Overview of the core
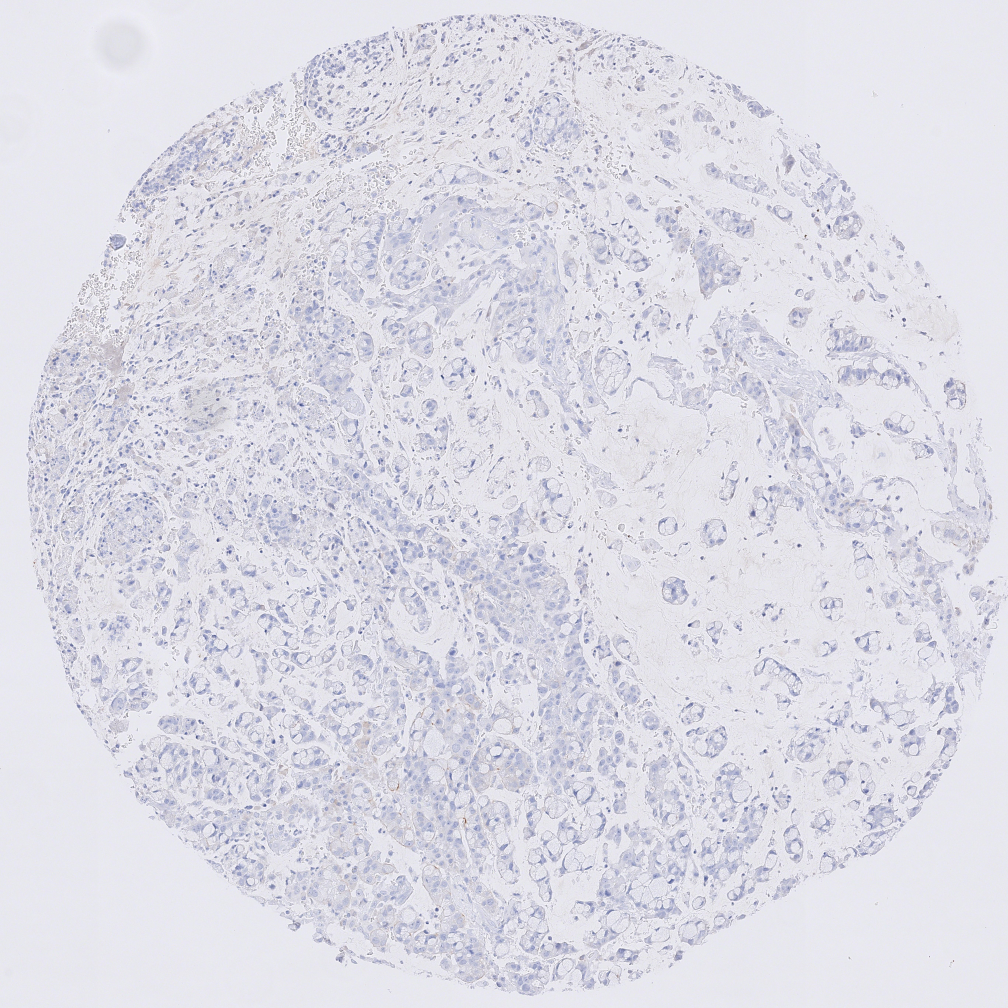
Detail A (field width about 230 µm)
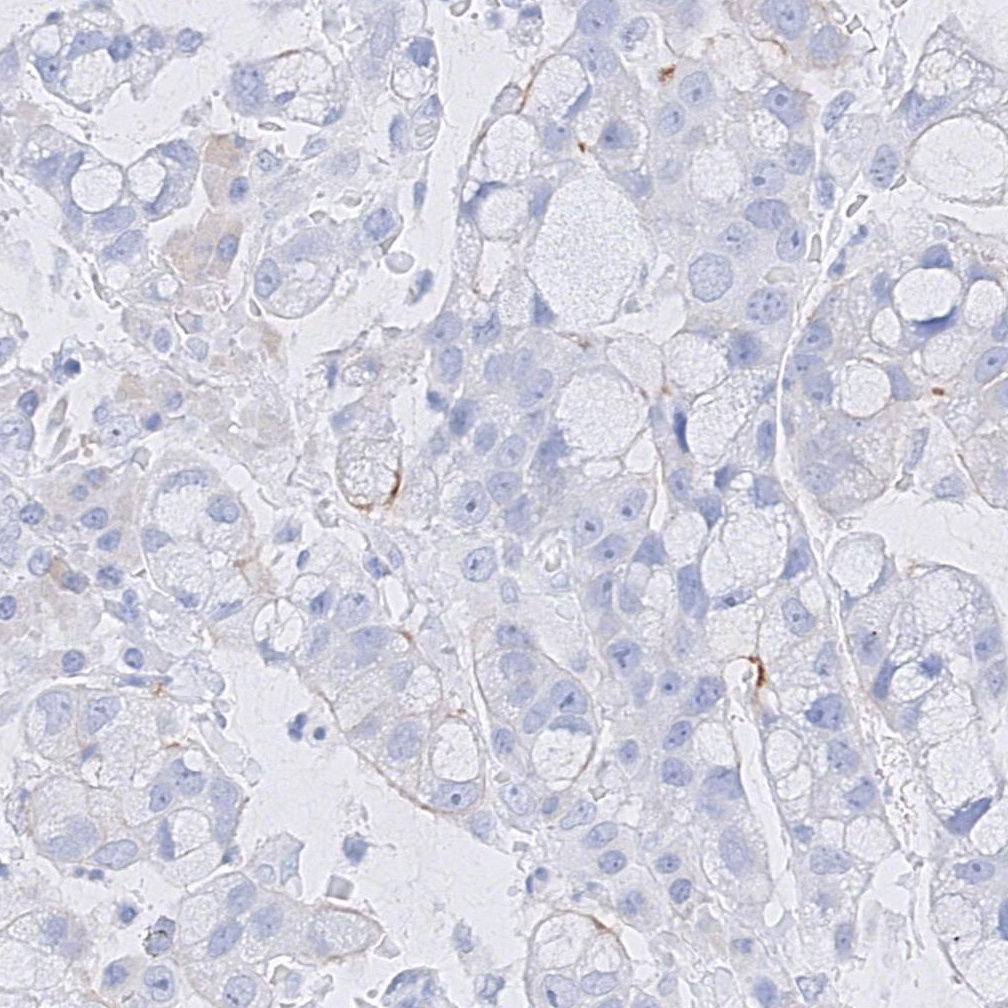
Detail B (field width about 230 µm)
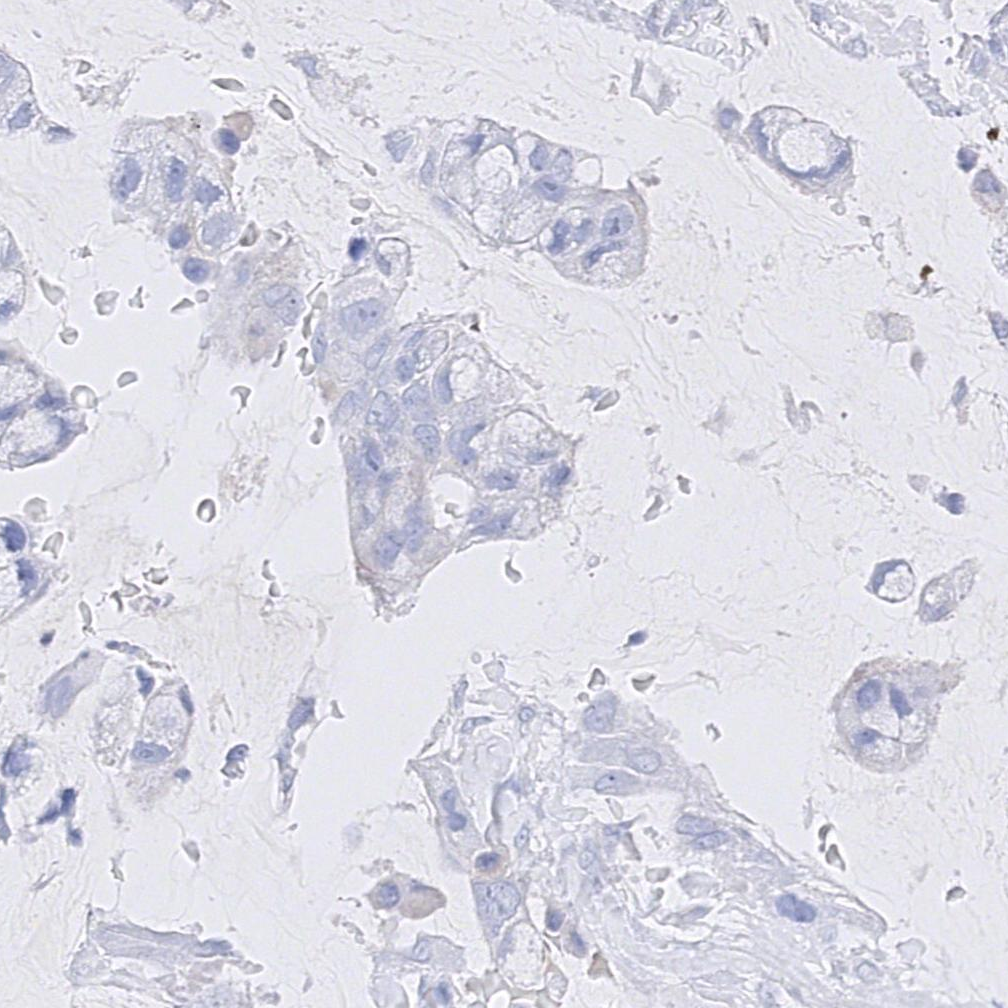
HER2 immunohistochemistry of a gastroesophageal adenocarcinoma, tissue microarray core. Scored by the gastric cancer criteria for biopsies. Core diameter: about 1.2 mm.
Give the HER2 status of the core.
HER2 status: negative.